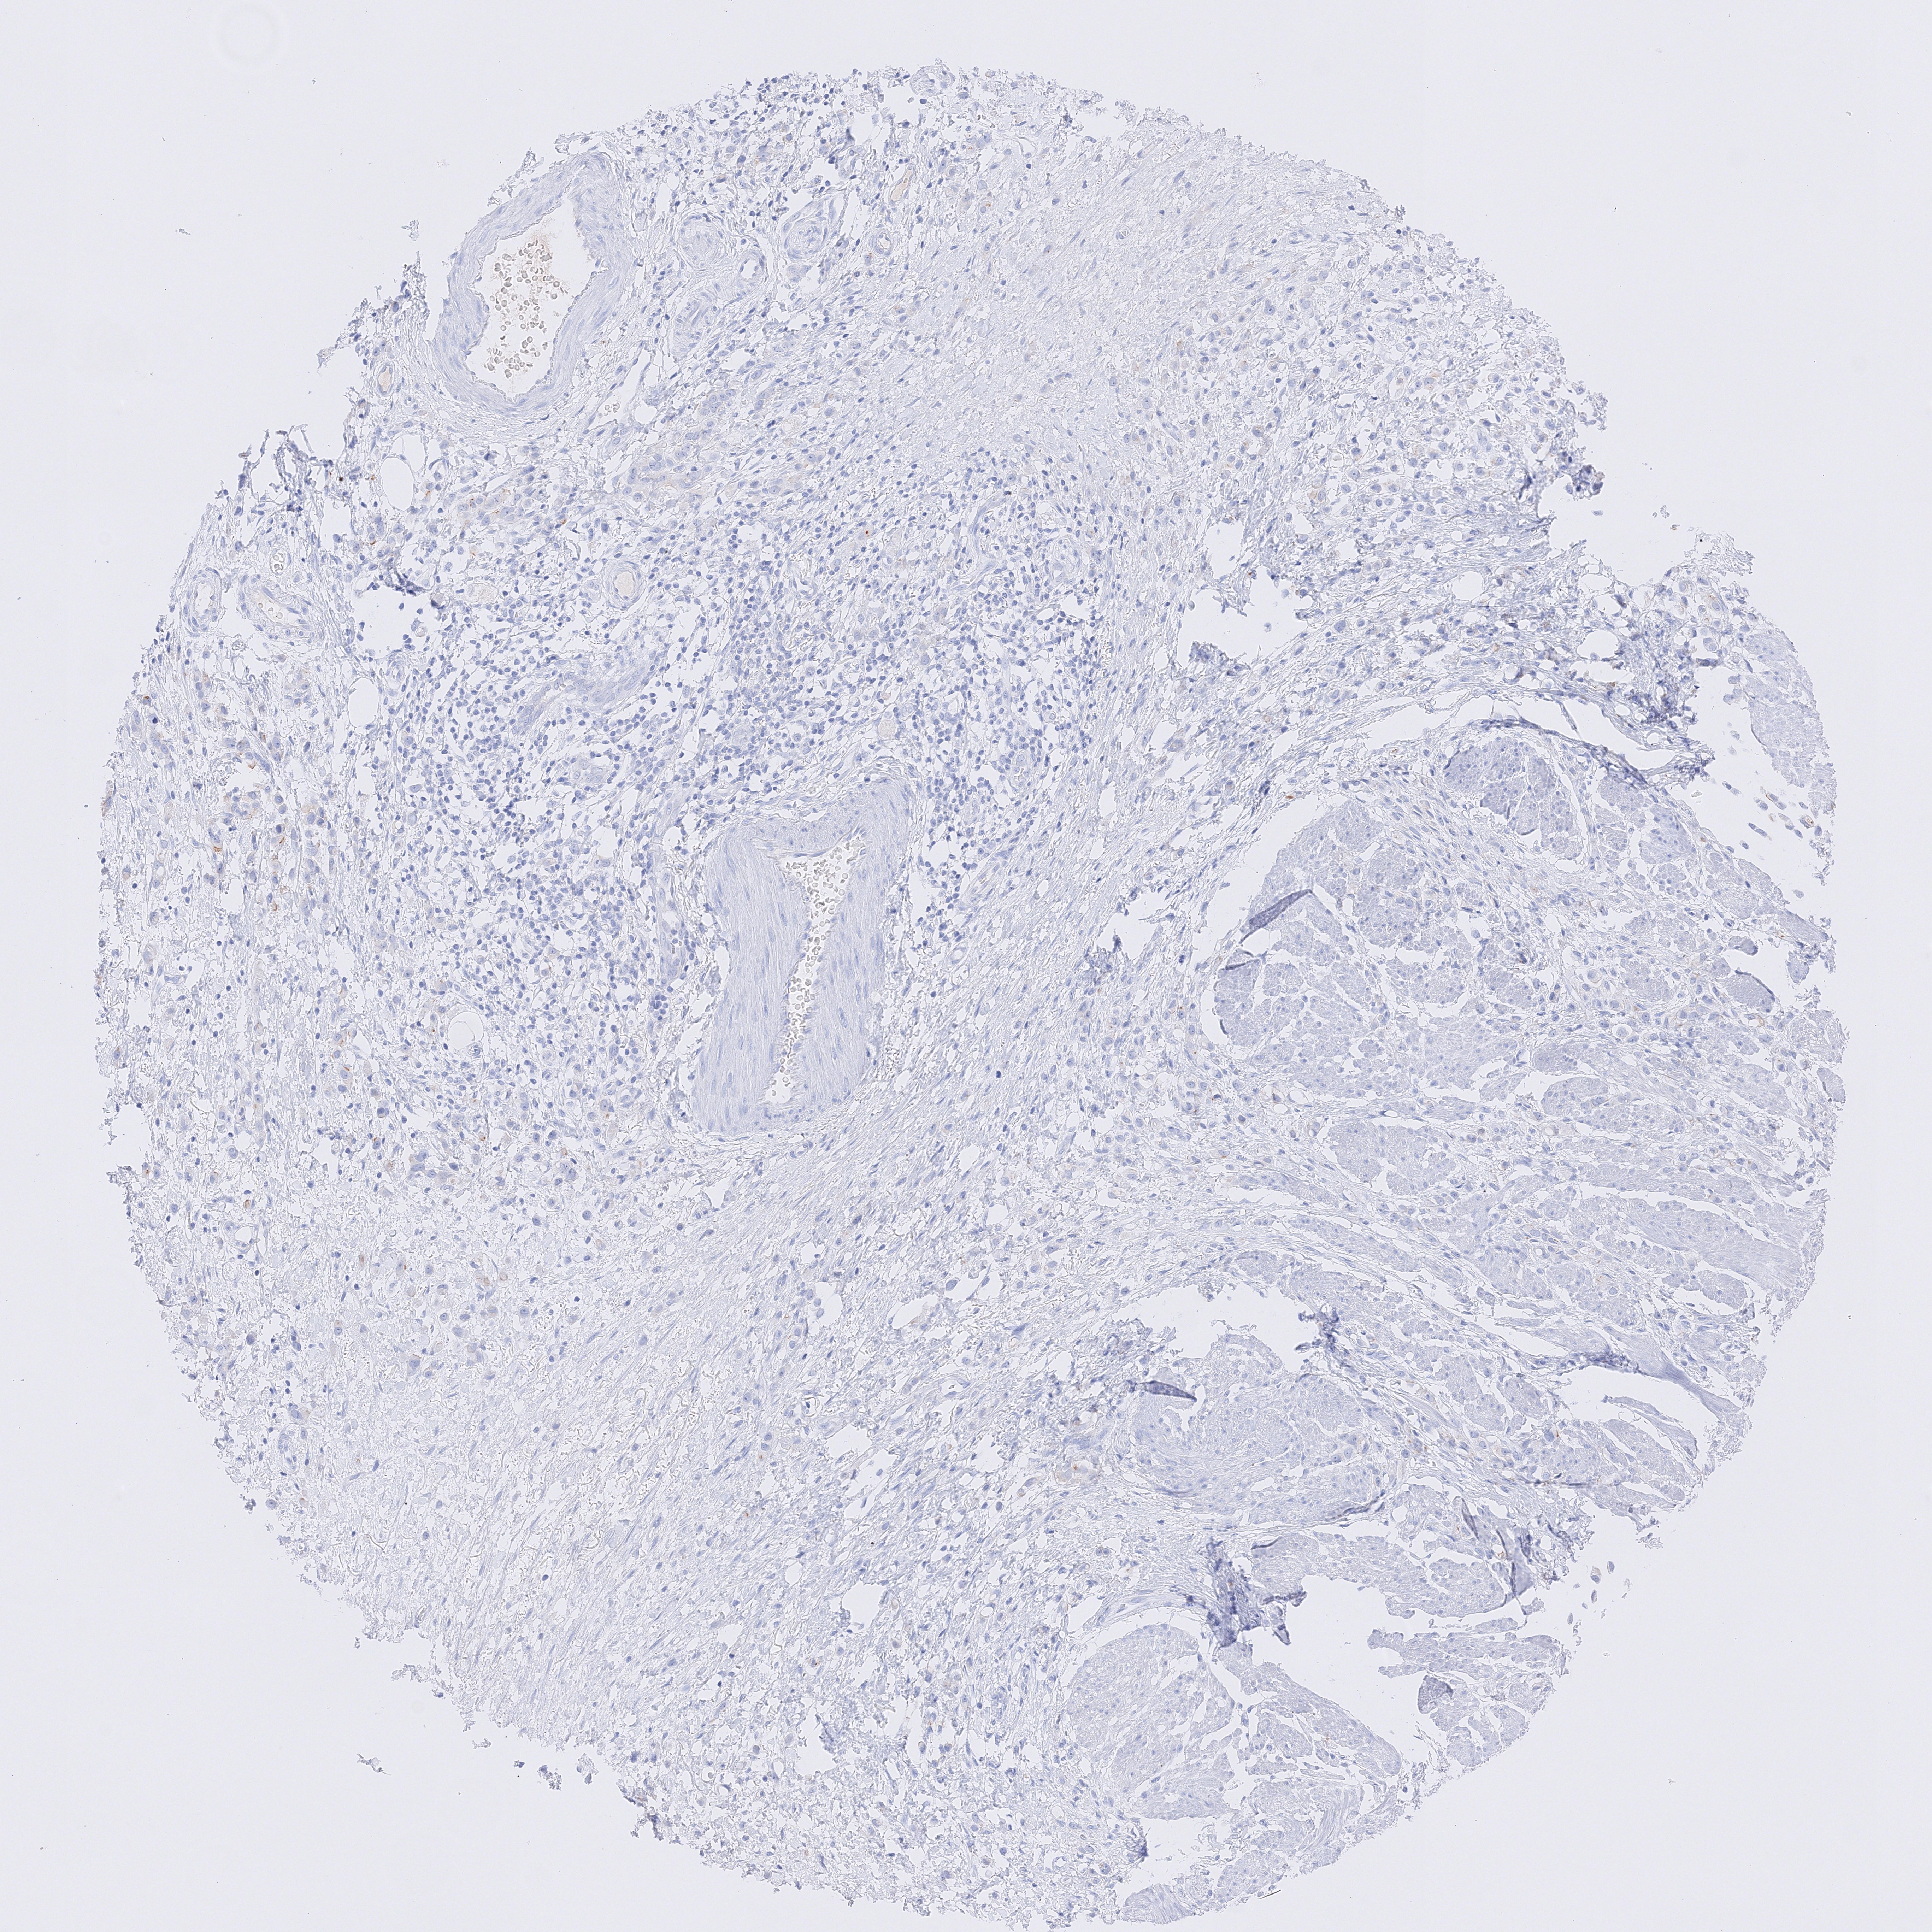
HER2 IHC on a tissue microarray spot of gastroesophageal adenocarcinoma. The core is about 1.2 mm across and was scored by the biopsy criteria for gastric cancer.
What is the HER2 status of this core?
This core's HER2 status is negative.